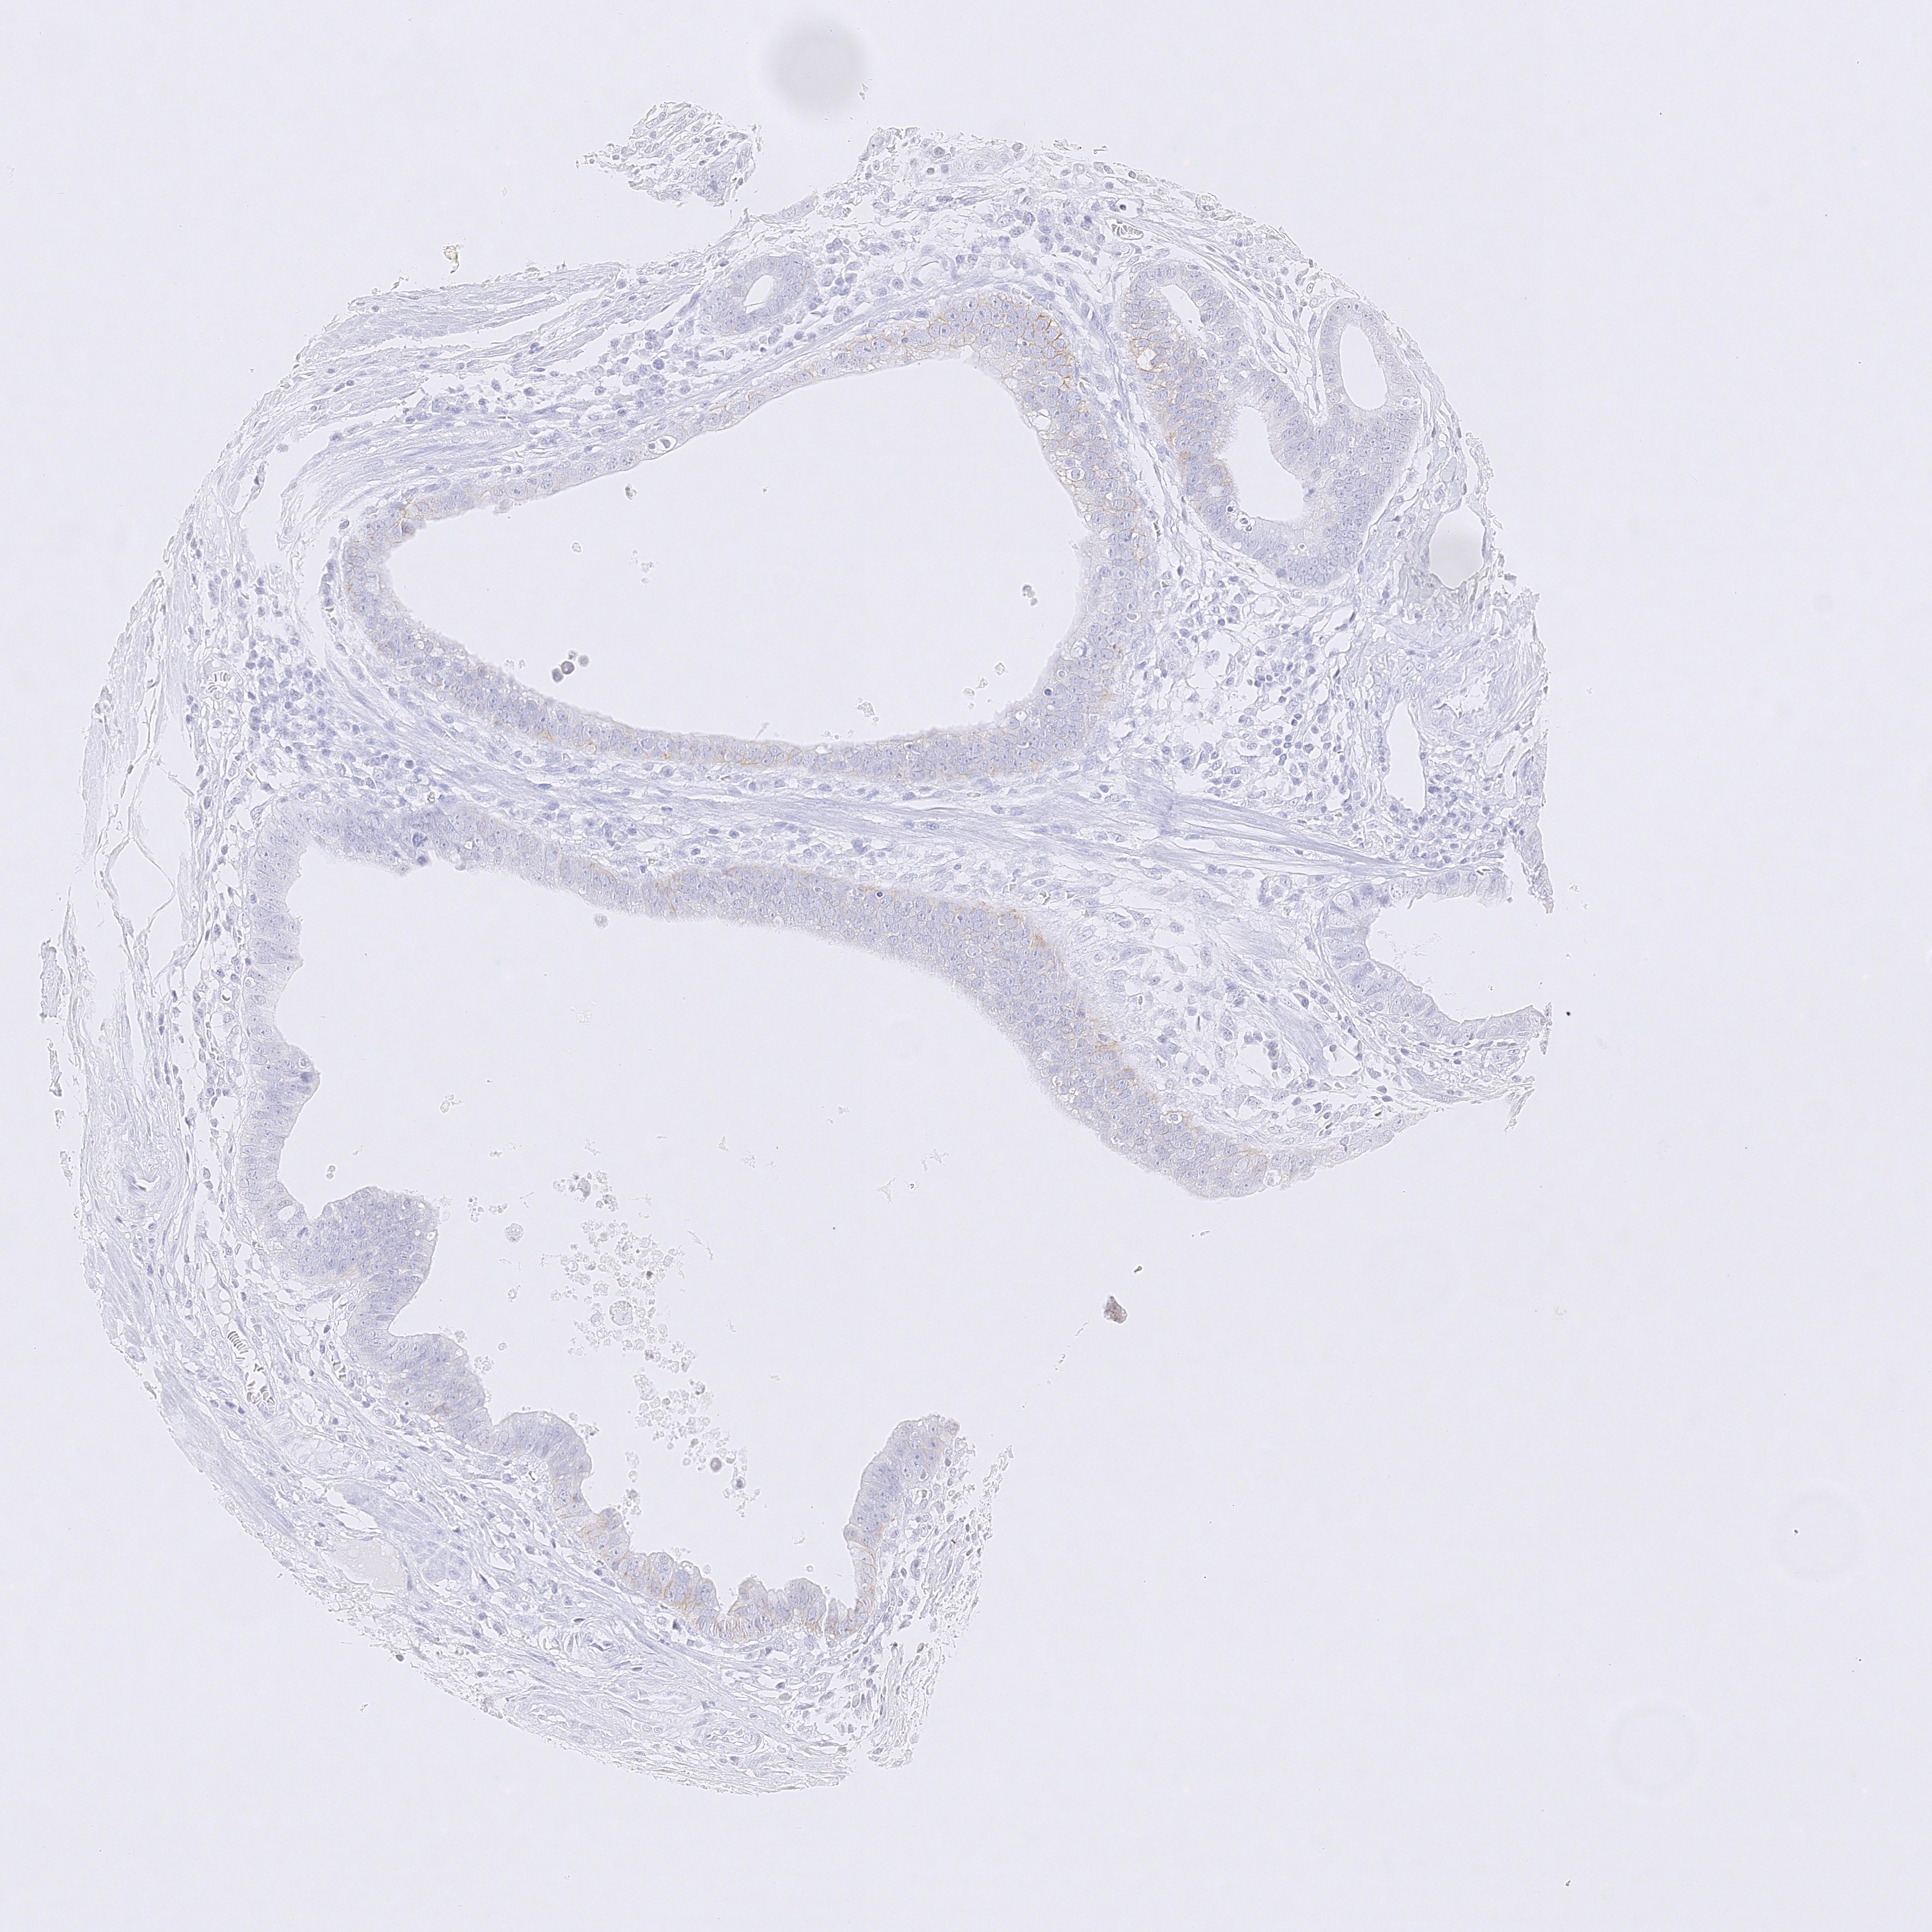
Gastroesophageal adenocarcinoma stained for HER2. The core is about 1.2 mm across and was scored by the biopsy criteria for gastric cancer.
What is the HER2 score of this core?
Score 0, which is negative.